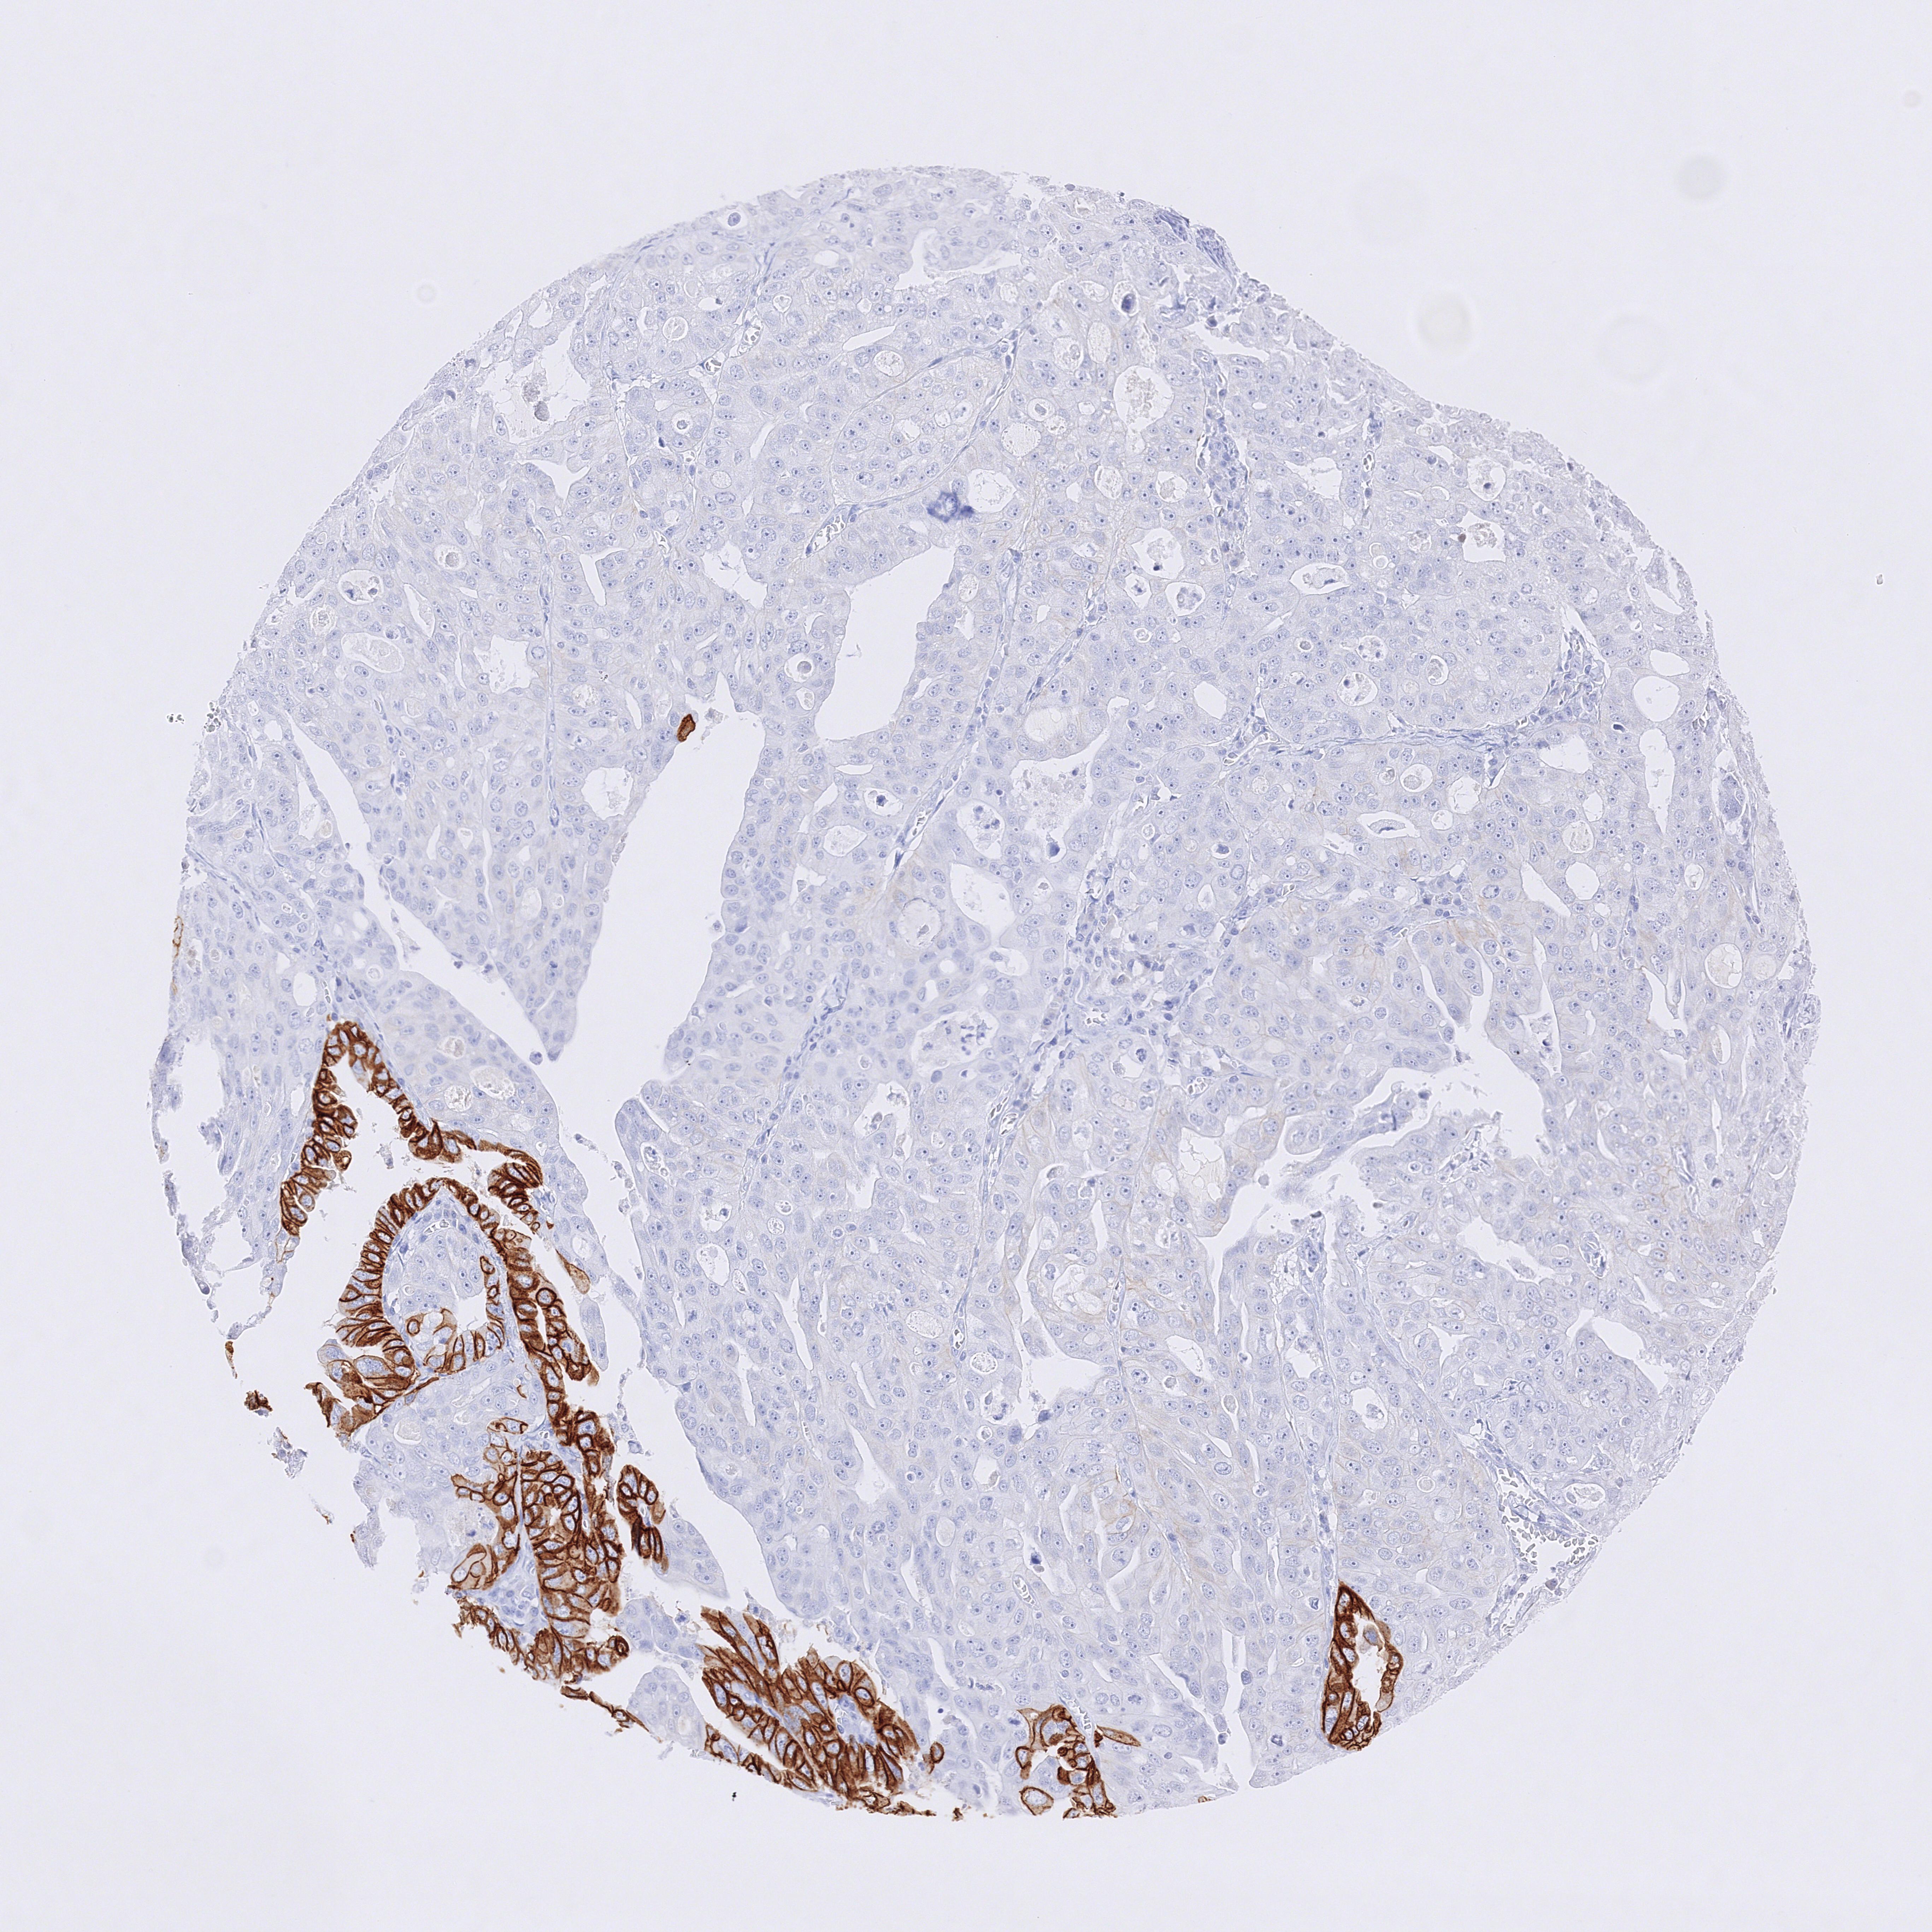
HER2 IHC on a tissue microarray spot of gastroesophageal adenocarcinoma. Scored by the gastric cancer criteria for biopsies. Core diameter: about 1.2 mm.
HER2 IHC score: 3+ (positive).